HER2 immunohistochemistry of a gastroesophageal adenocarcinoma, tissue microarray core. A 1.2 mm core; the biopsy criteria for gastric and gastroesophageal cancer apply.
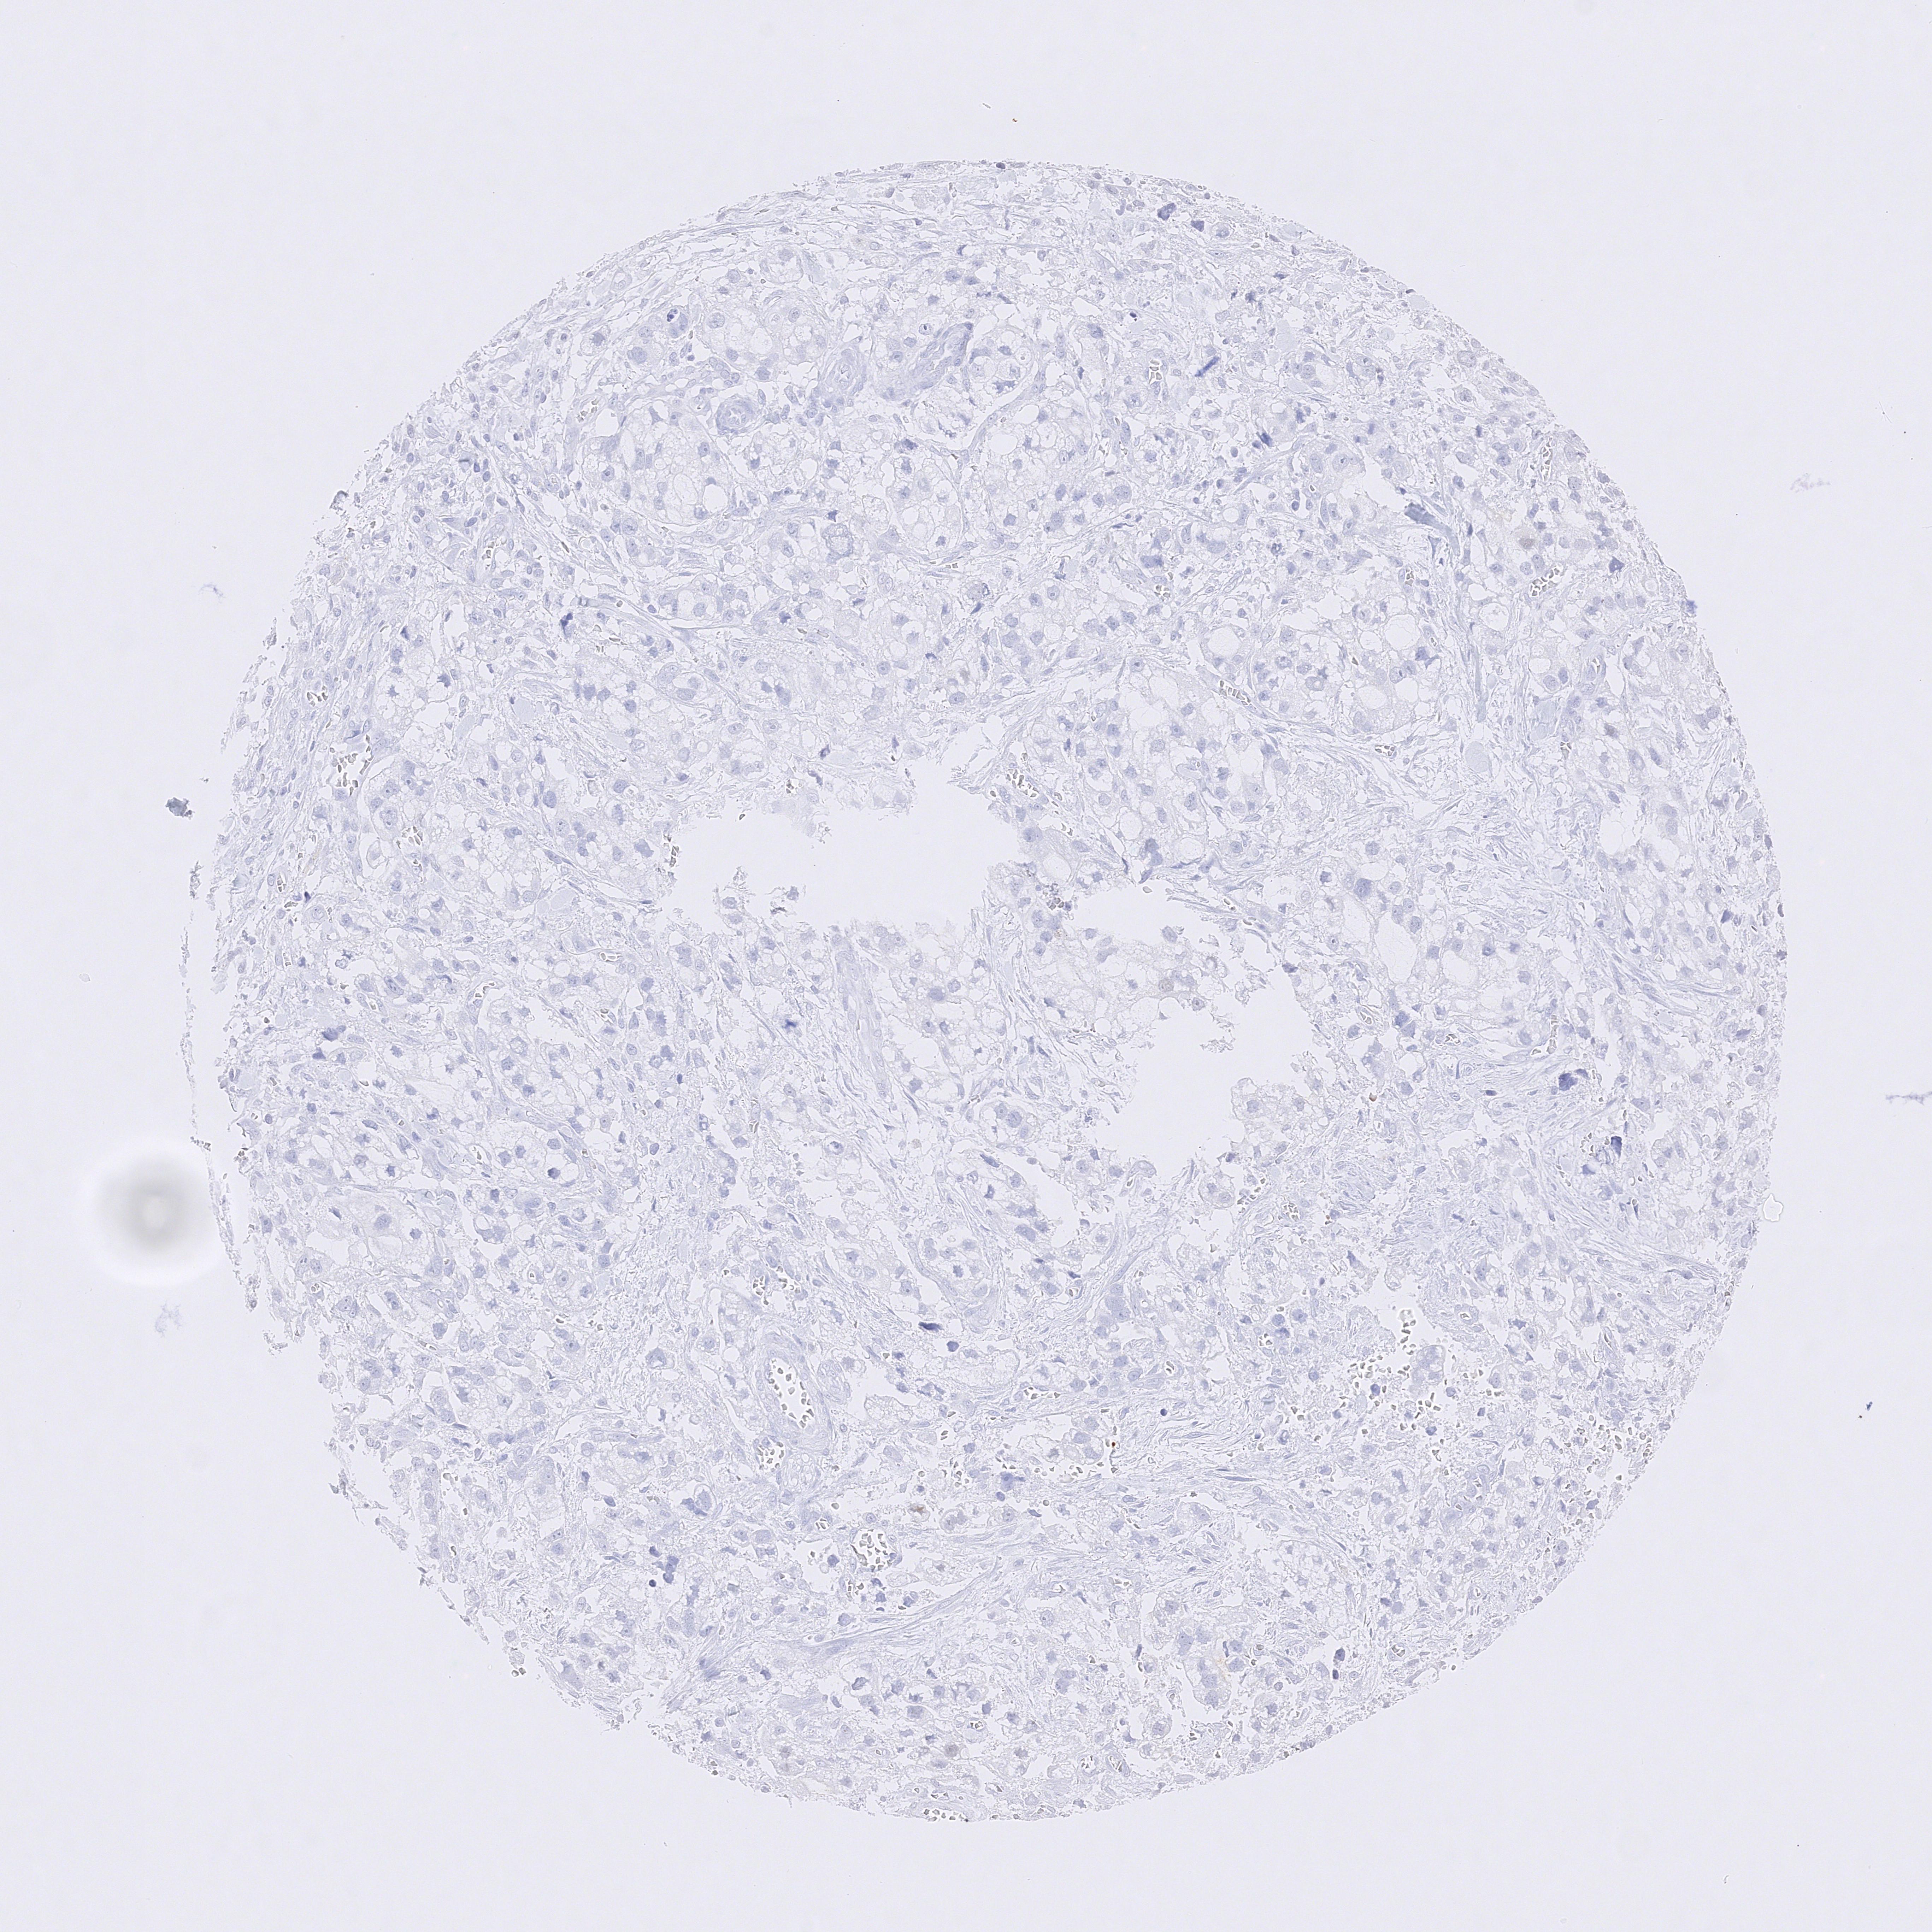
Negative for HER2 by immunohistochemistry (score 0).